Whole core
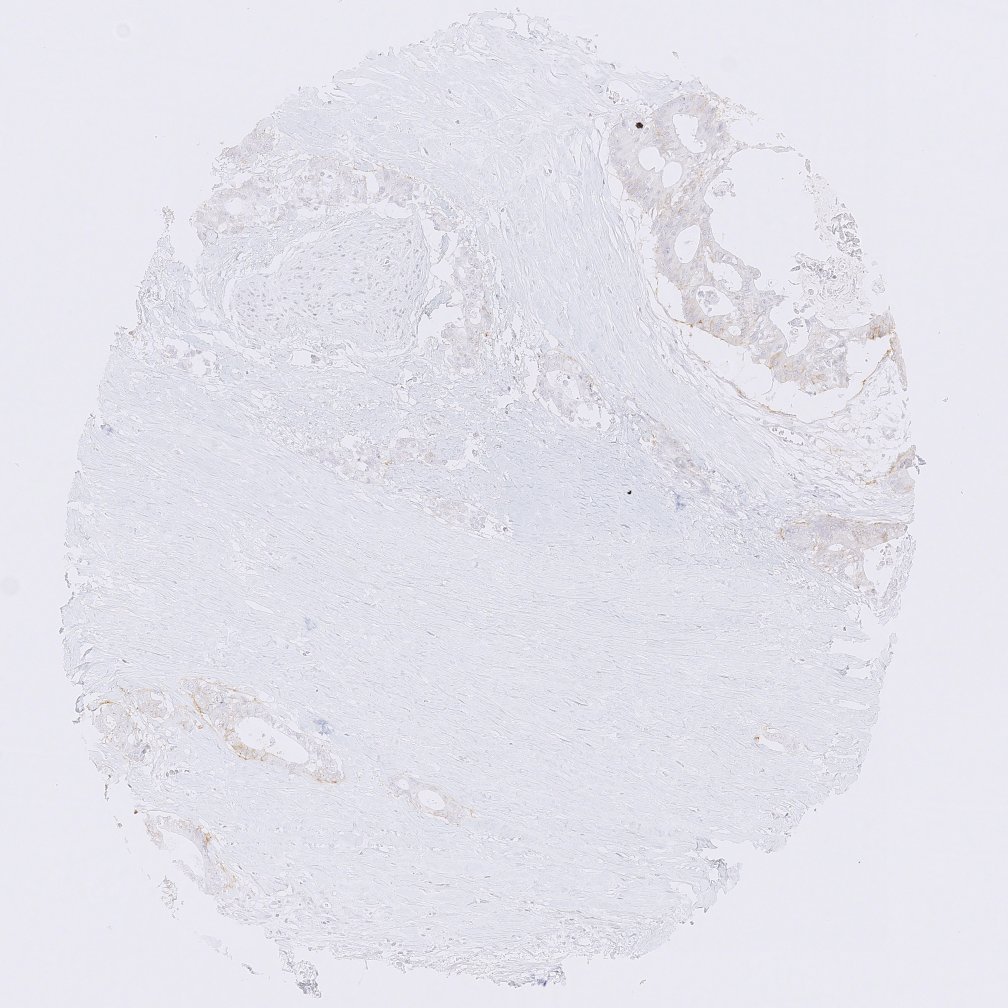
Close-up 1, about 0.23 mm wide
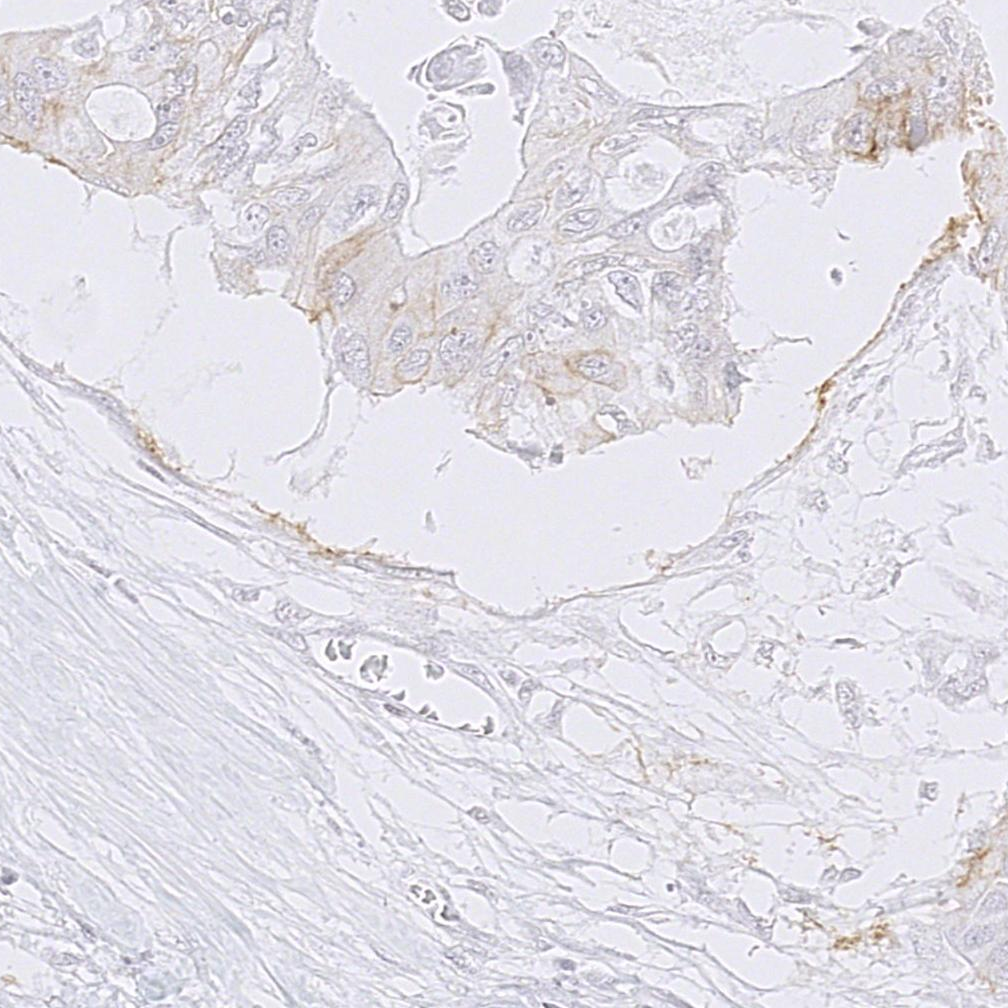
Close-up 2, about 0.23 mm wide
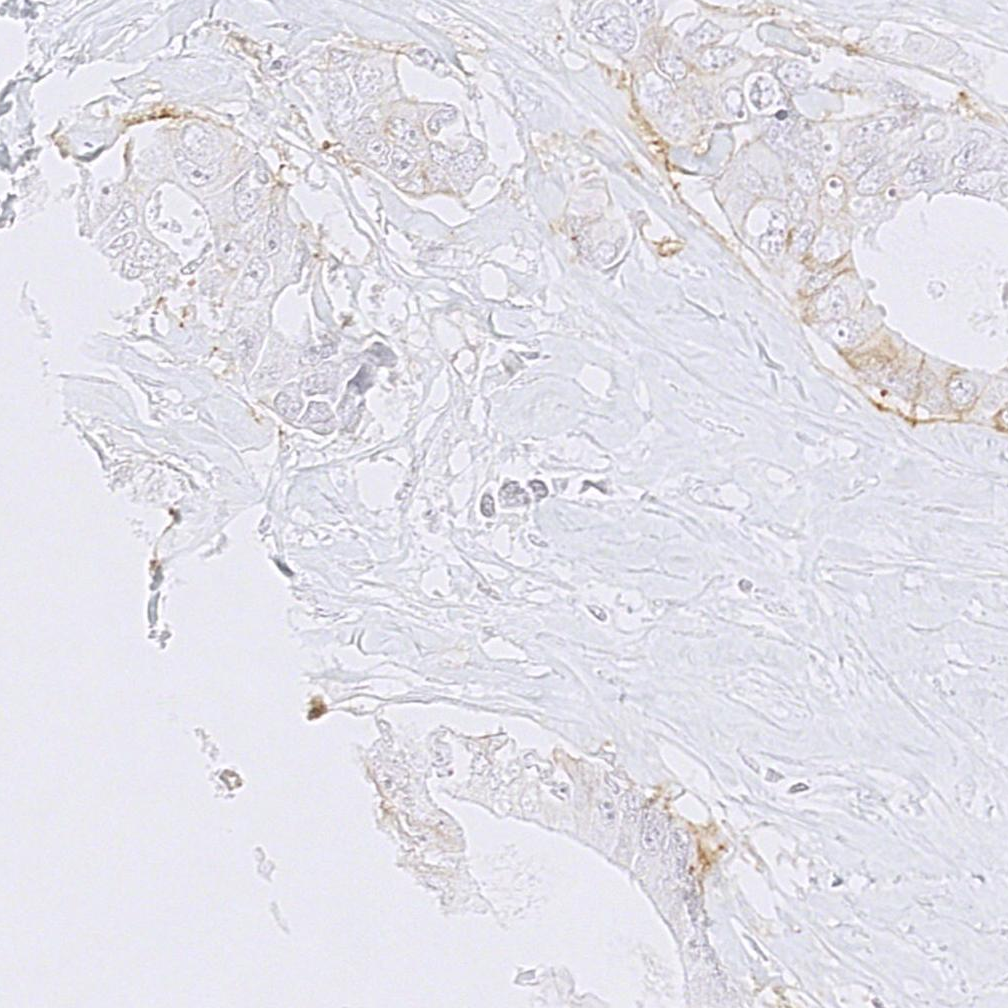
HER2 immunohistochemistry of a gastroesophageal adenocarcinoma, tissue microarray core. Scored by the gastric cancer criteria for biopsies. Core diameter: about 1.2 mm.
HER2 score: 1+, negative. This score means very weak membrane staining in a group of at least 5 tumor cells.